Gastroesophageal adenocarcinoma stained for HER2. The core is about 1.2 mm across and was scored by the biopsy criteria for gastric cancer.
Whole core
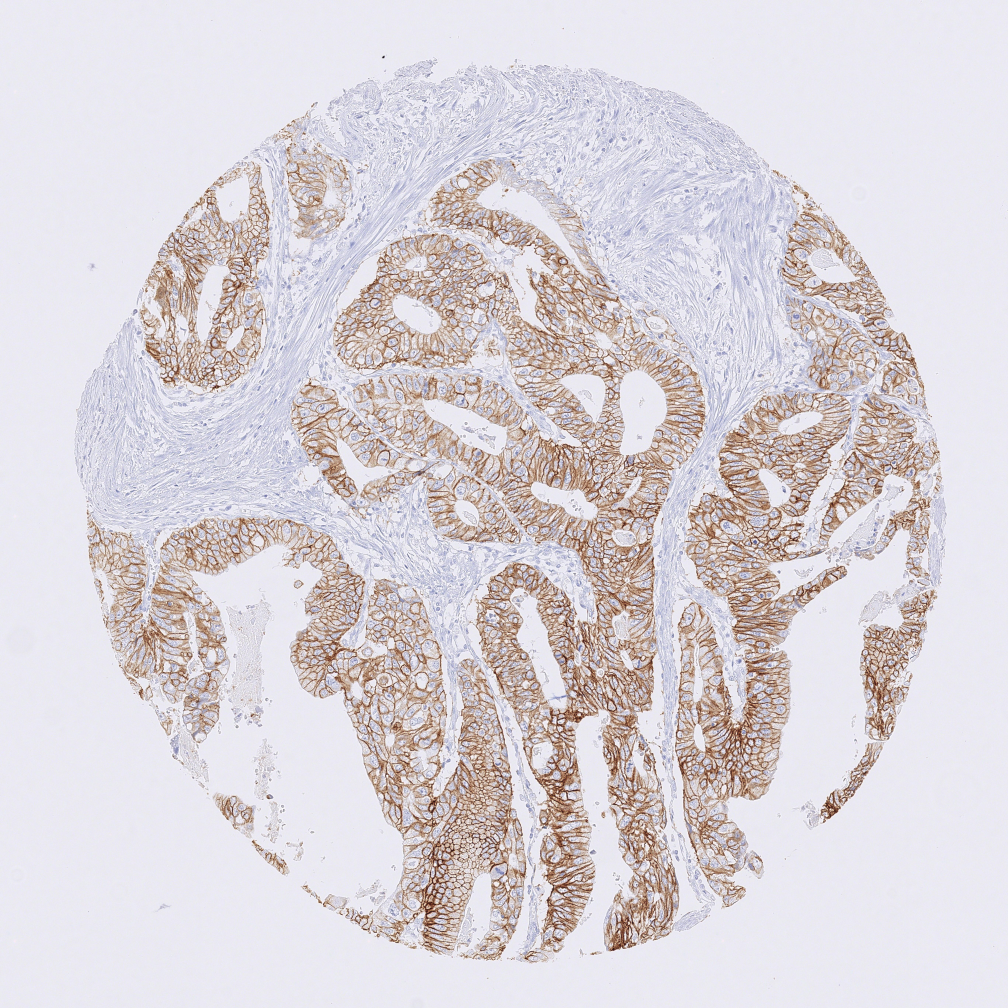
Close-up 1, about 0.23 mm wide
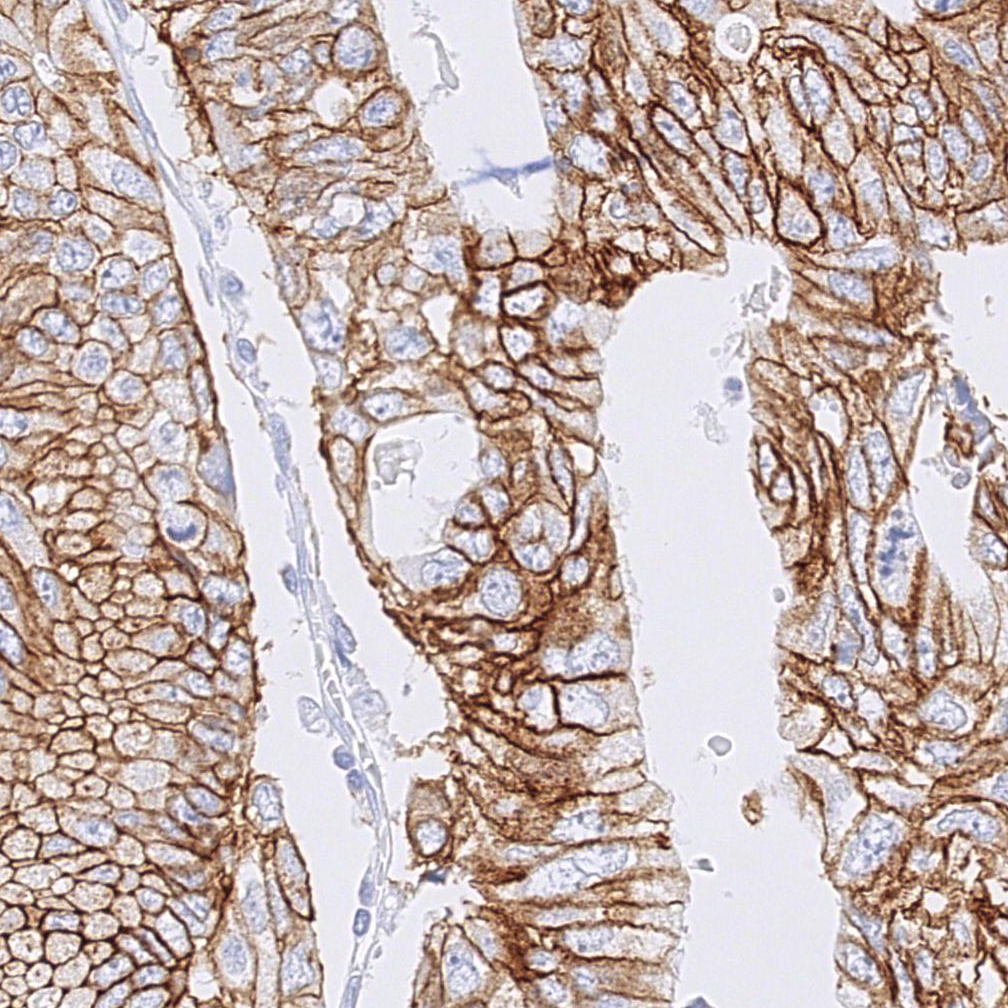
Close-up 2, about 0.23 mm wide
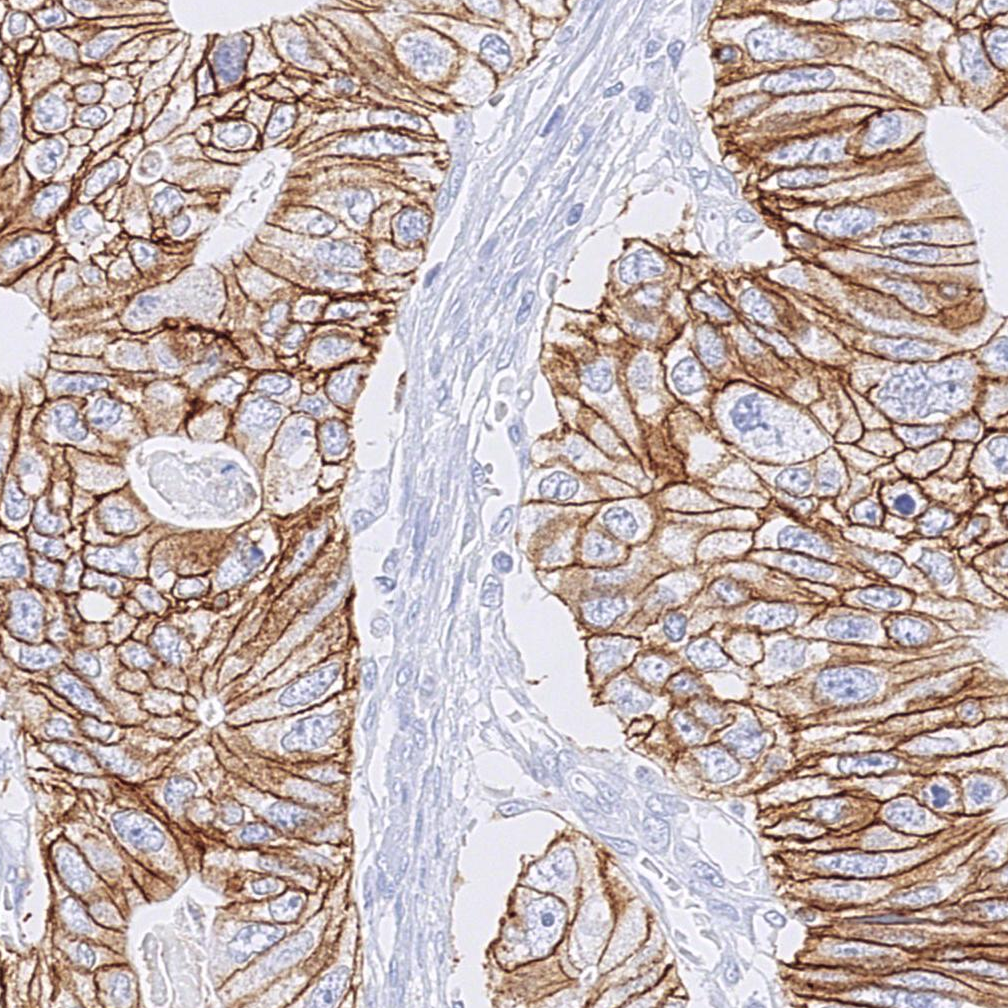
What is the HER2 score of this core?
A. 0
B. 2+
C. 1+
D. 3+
D. 3+